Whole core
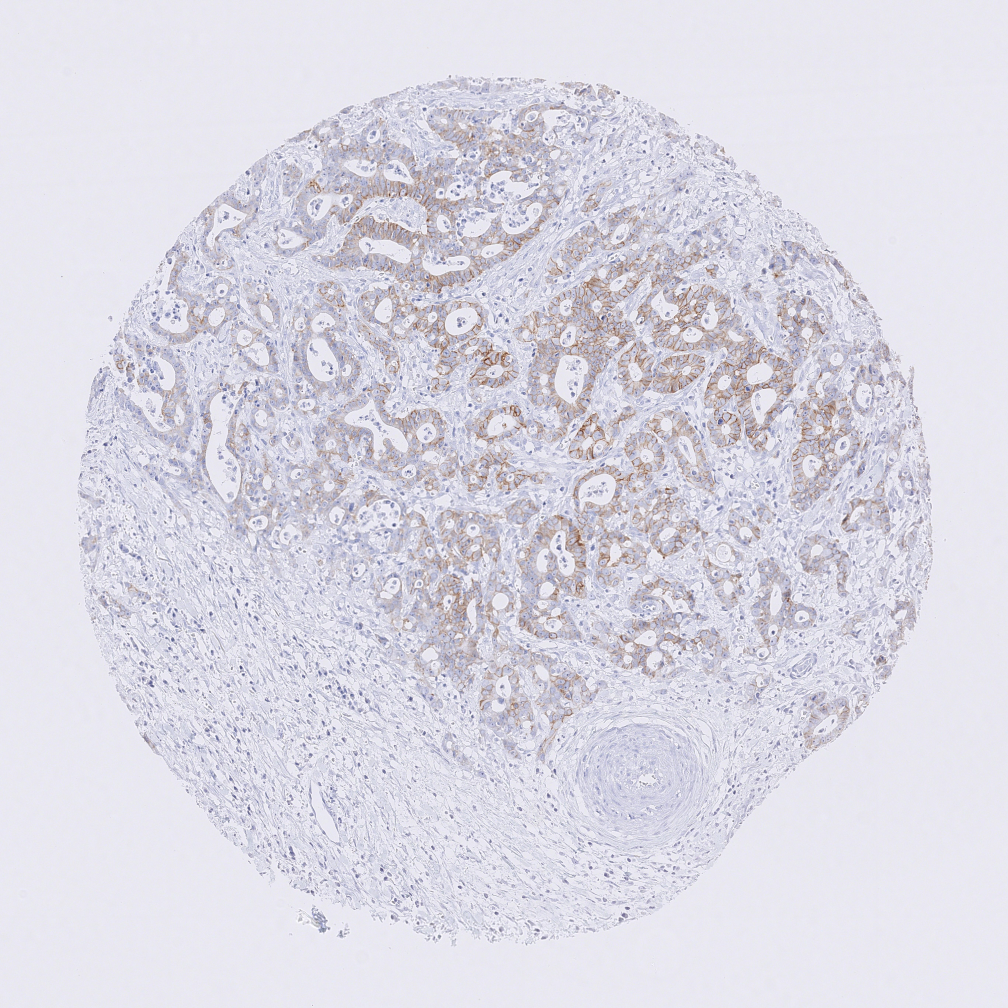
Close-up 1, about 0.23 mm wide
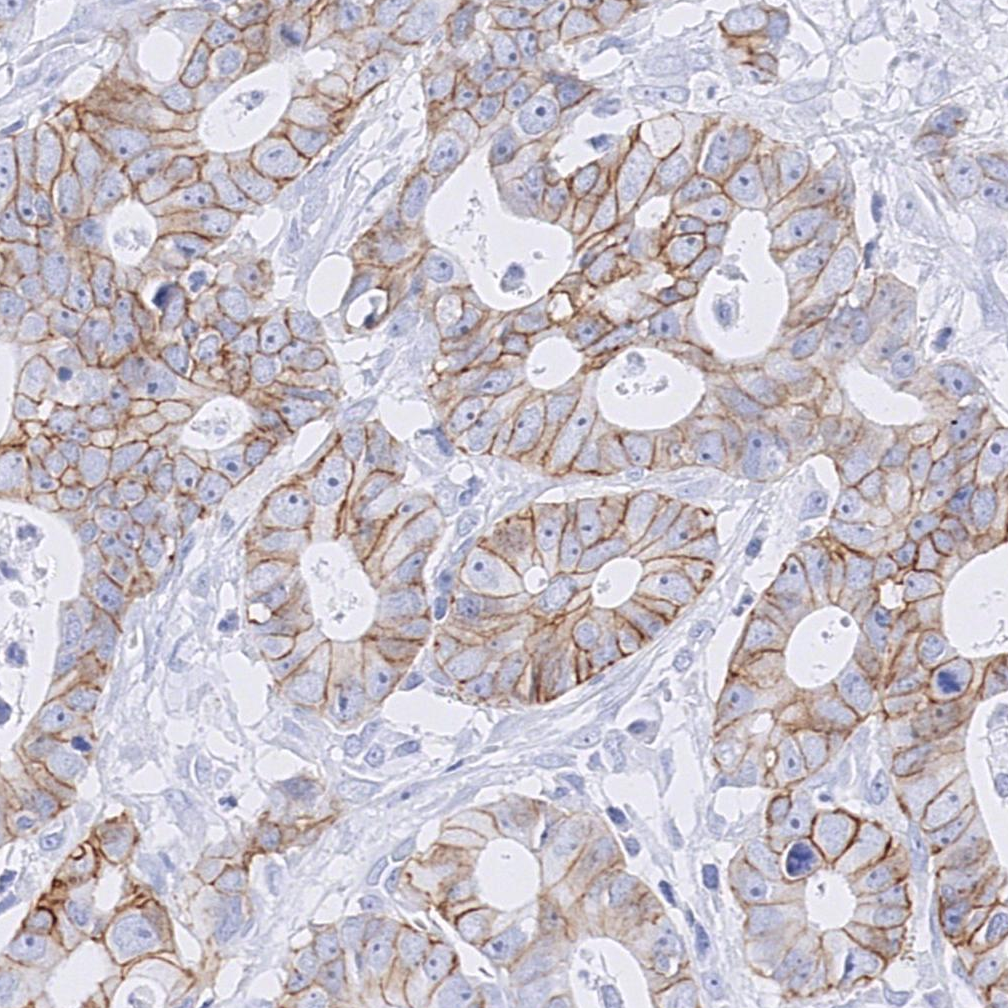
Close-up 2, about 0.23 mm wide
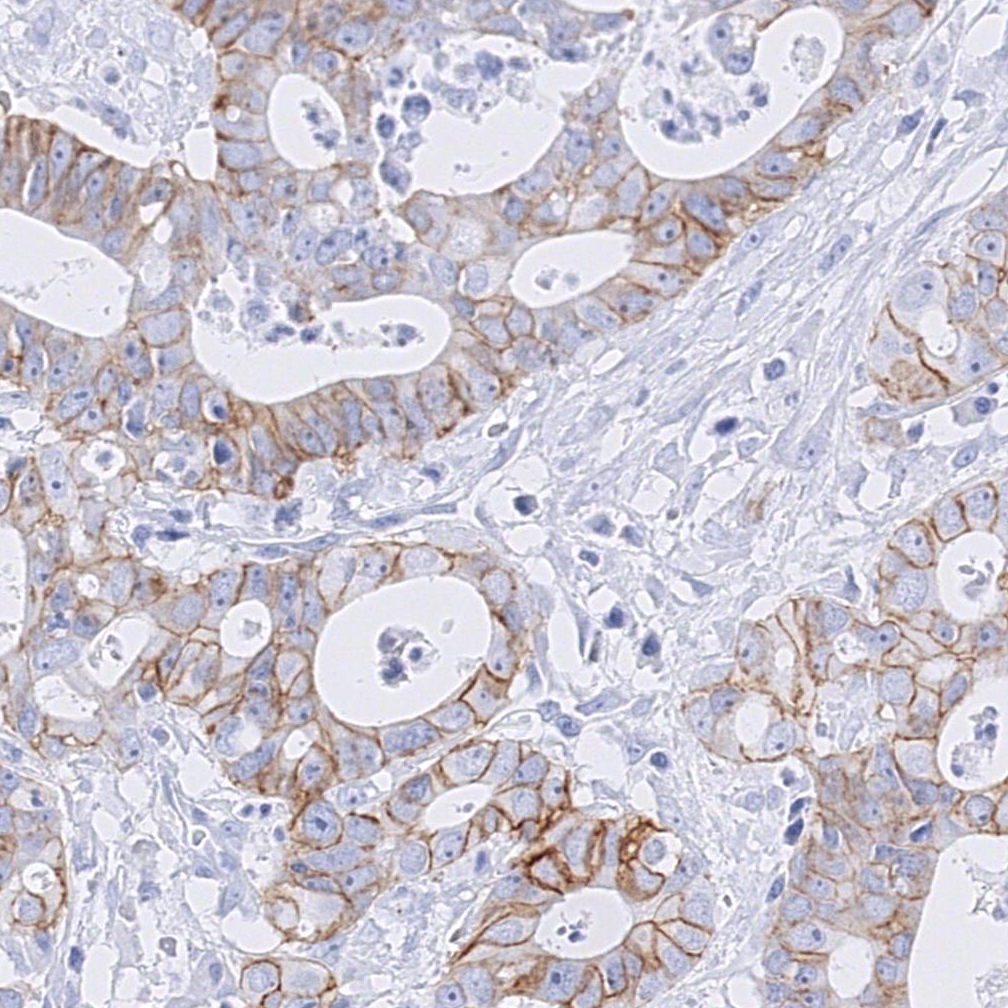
HER2 immunohistochemistry of a gastroesophageal adenocarcinoma, tissue microarray core.
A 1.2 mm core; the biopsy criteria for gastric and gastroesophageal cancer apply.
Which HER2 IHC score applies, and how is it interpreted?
IHC score 2+, defined as a cluster of 5 or more tumor cells with weak to moderate membrane staining, complete, basolateral or lateral. The result is equivocal.
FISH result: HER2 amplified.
The final HER2 status is positive.